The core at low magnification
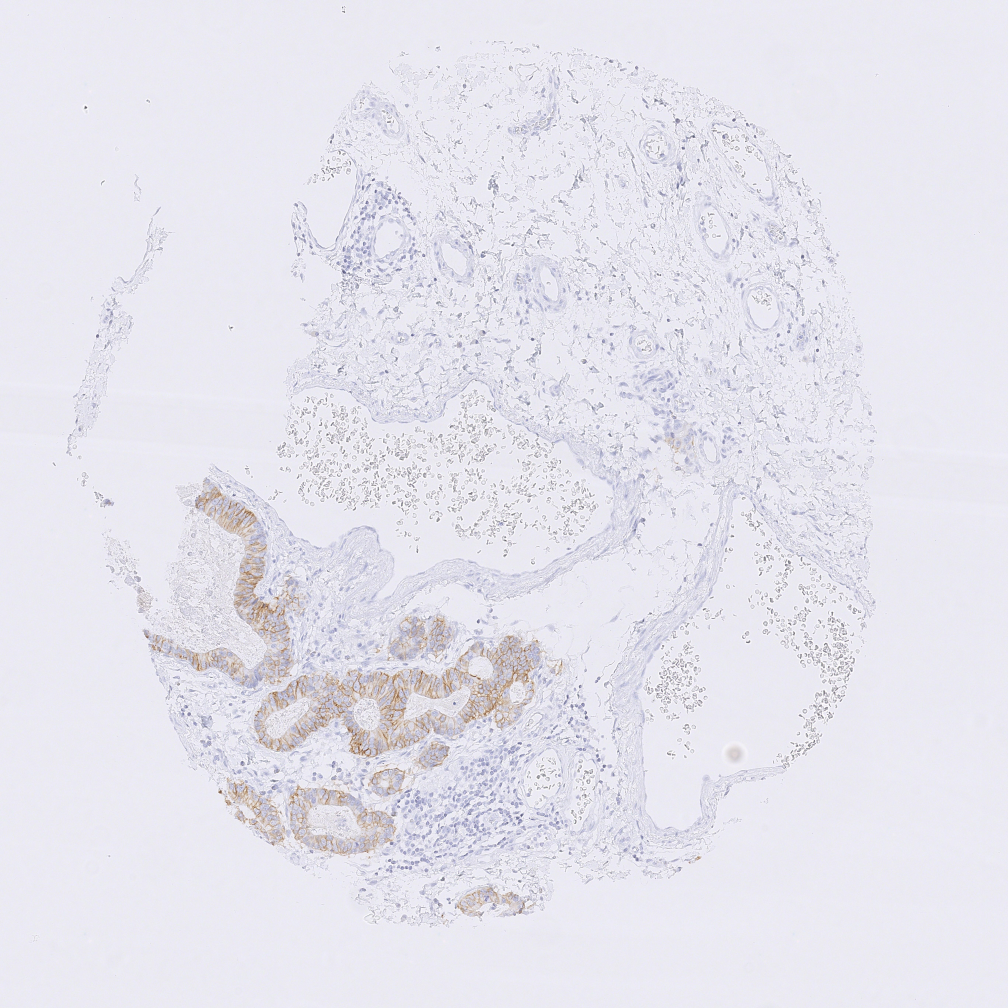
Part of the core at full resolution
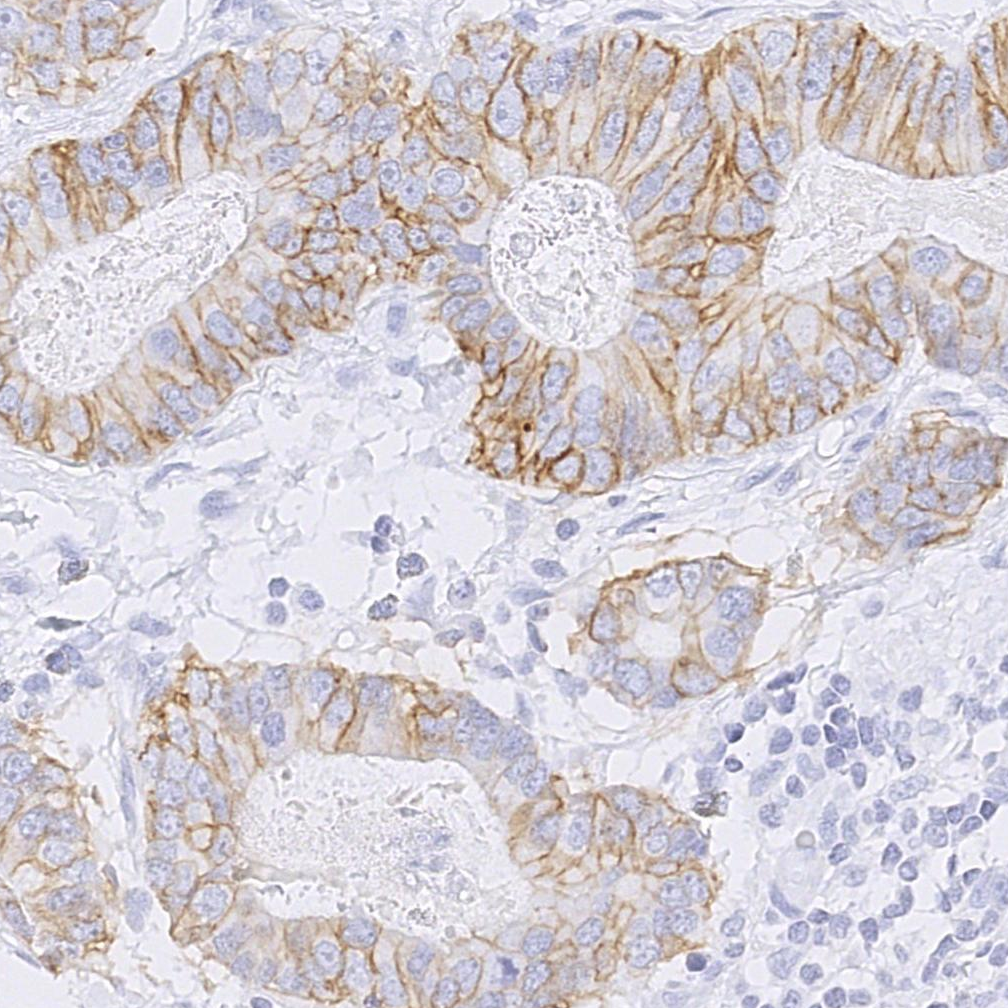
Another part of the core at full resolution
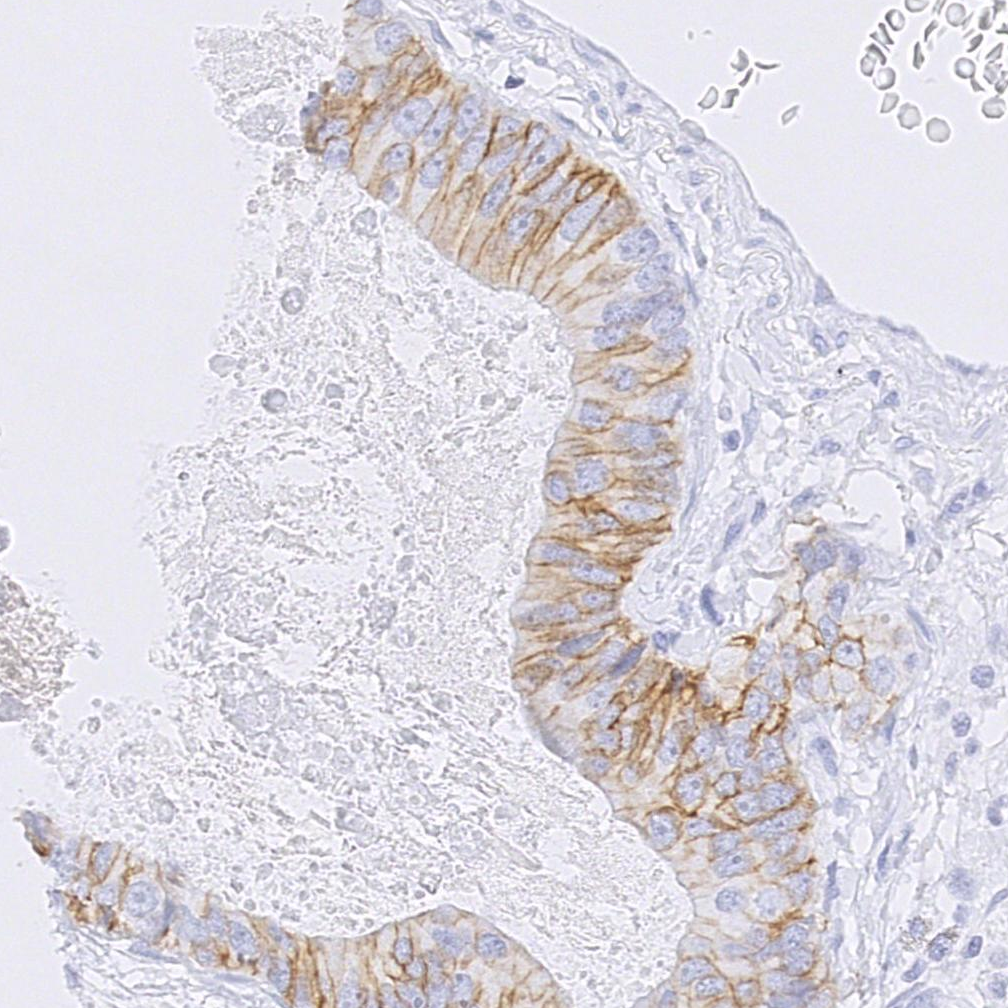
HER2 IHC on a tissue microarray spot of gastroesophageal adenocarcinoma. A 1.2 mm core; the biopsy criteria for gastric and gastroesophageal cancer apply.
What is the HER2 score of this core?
IHC score 2+, defined as a cluster of 5 or more tumor cells with weak to moderate membrane staining, complete, basolateral or lateral. The result is equivocal.
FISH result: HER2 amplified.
The final HER2 status is positive.